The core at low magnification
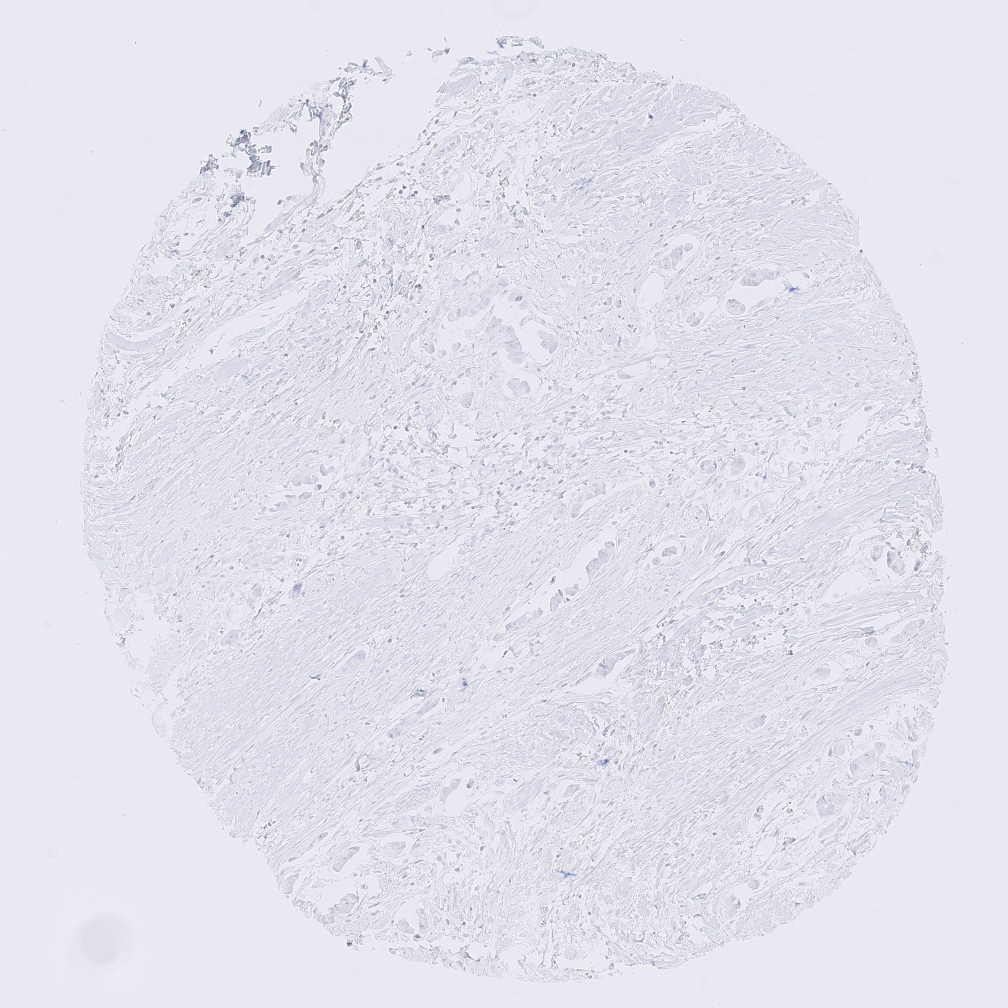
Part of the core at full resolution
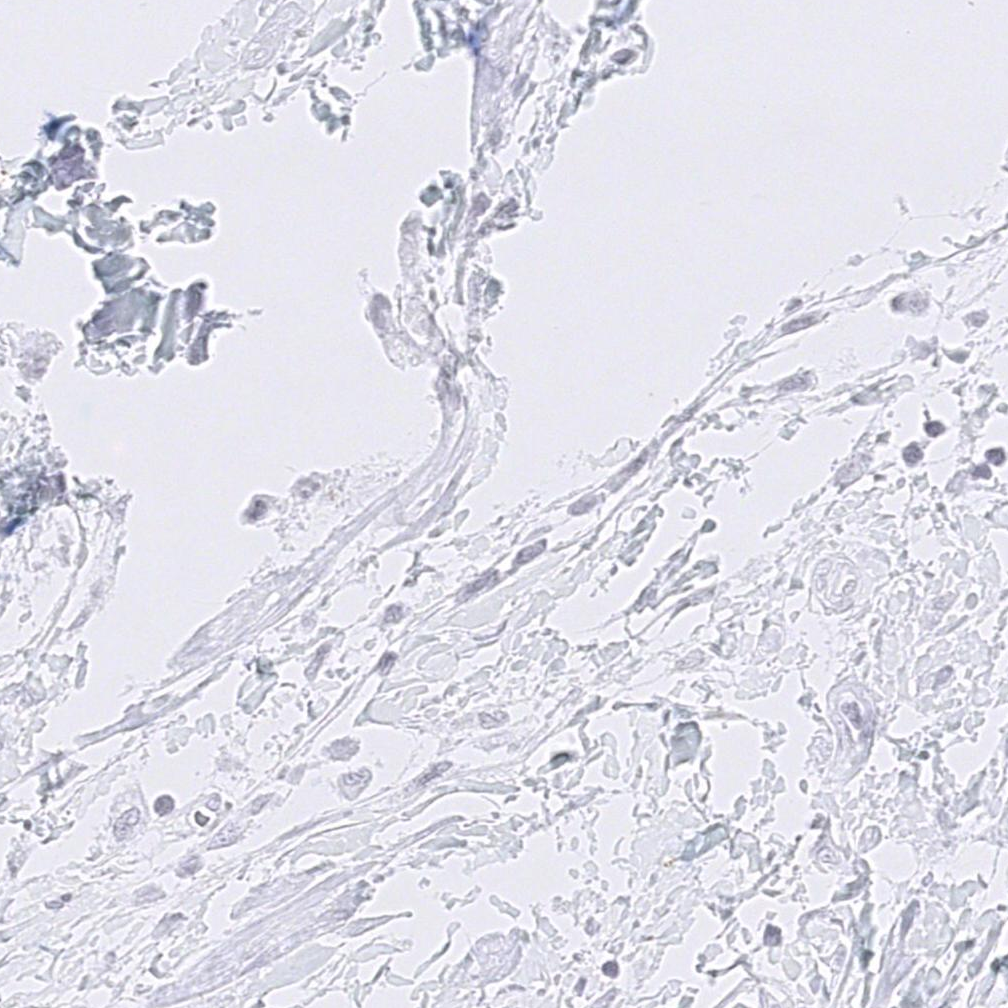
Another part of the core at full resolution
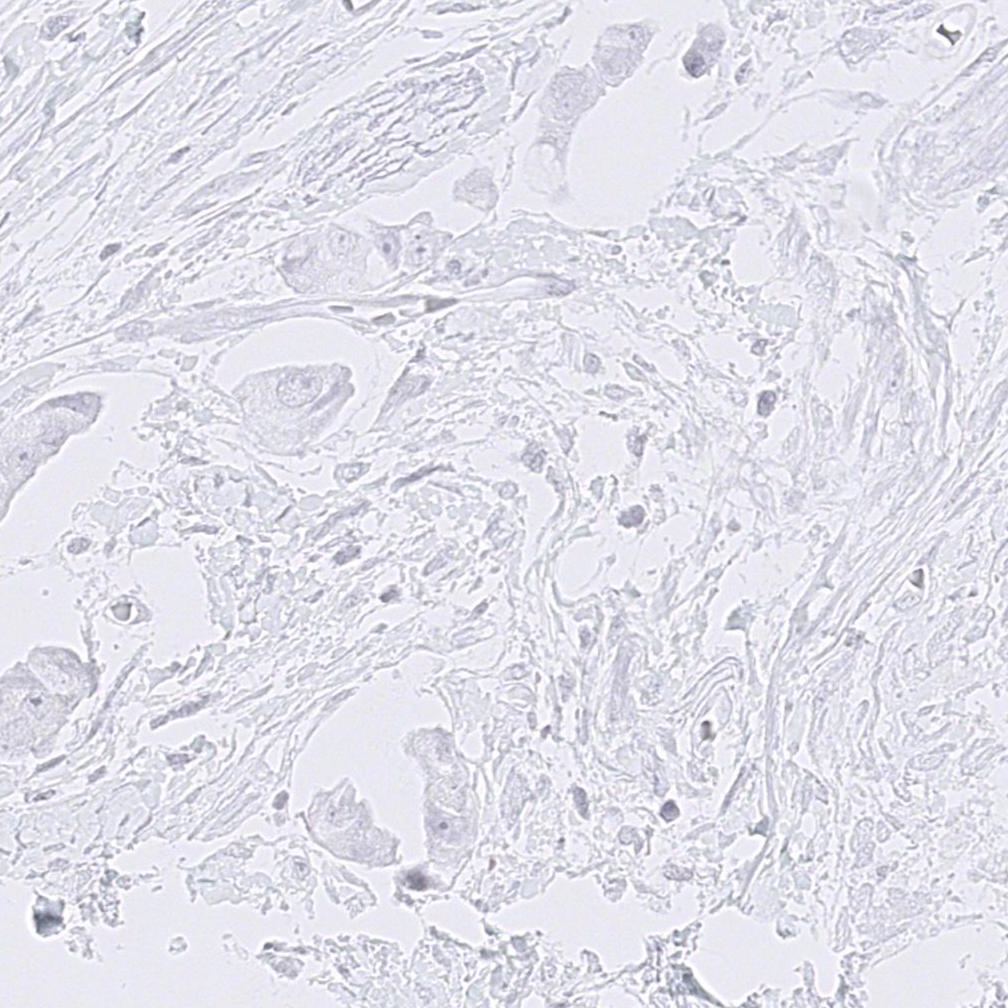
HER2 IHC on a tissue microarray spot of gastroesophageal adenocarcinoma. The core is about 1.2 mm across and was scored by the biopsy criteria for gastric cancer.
HER2 score: 0
Interpretation: negative